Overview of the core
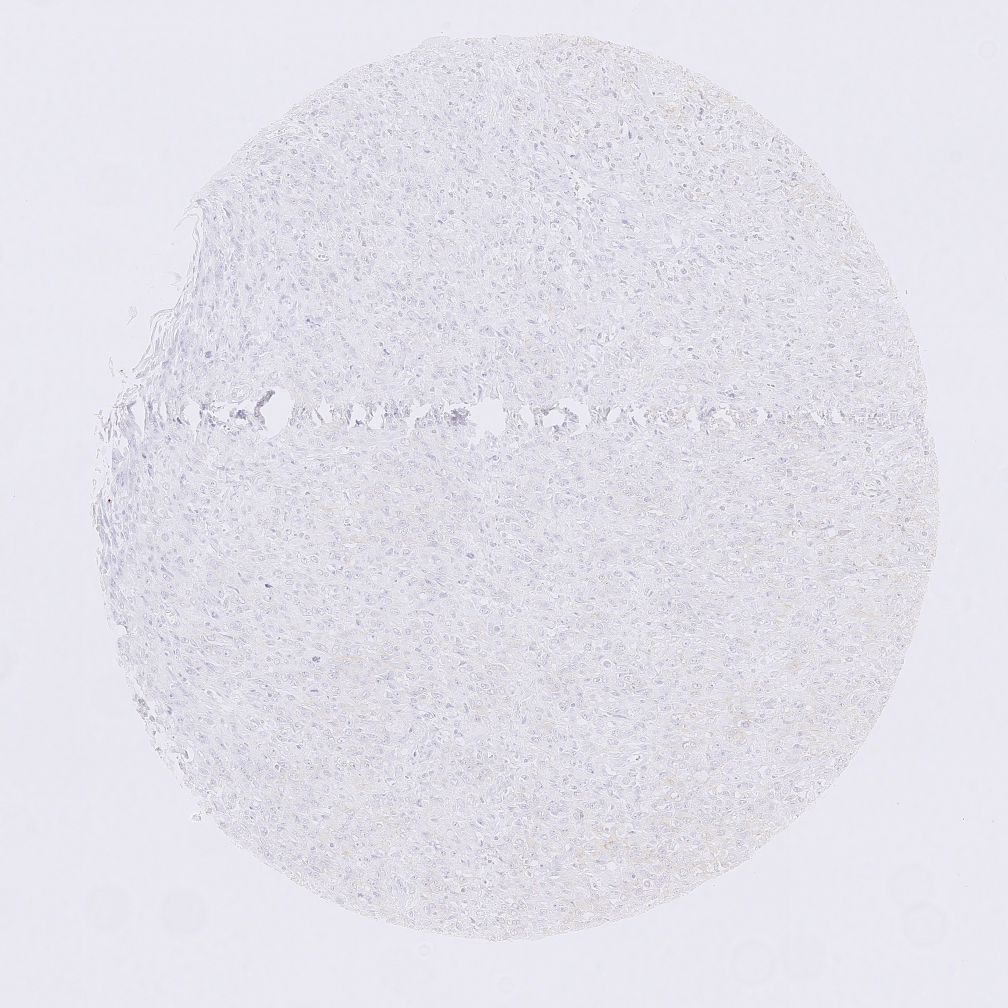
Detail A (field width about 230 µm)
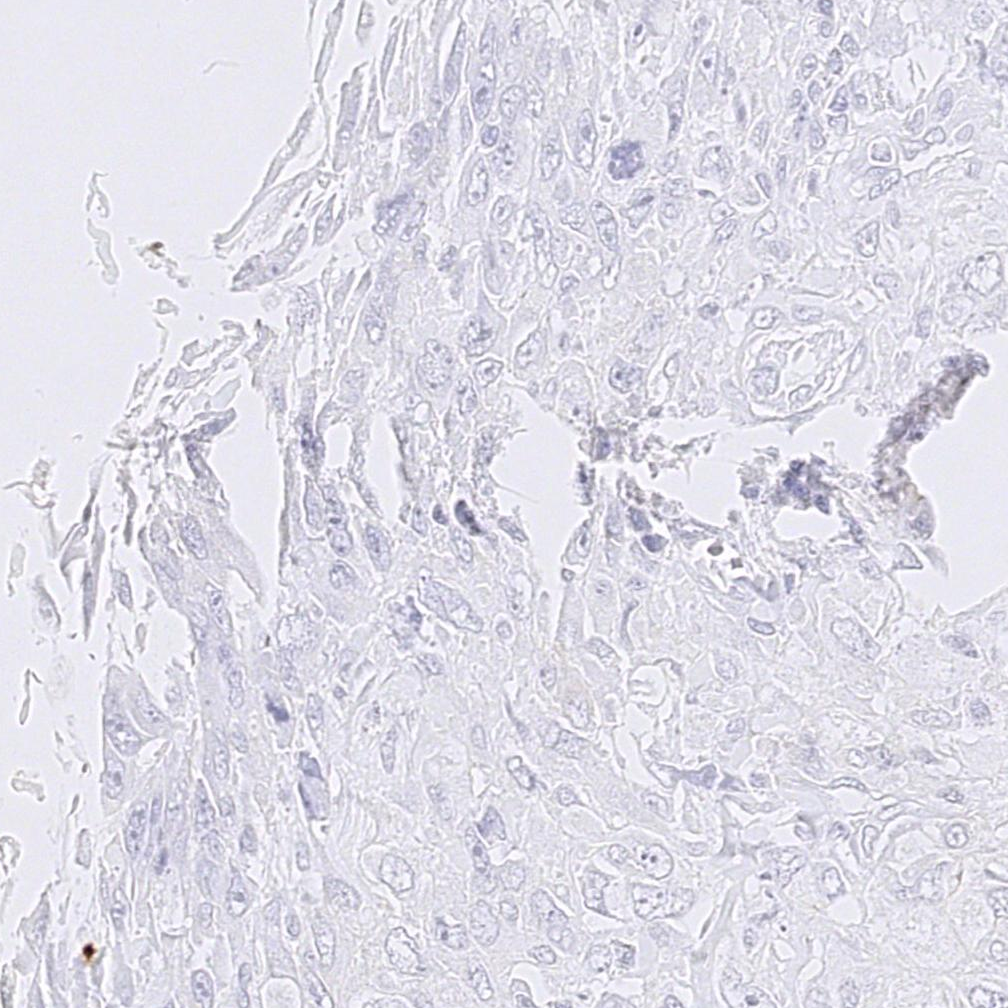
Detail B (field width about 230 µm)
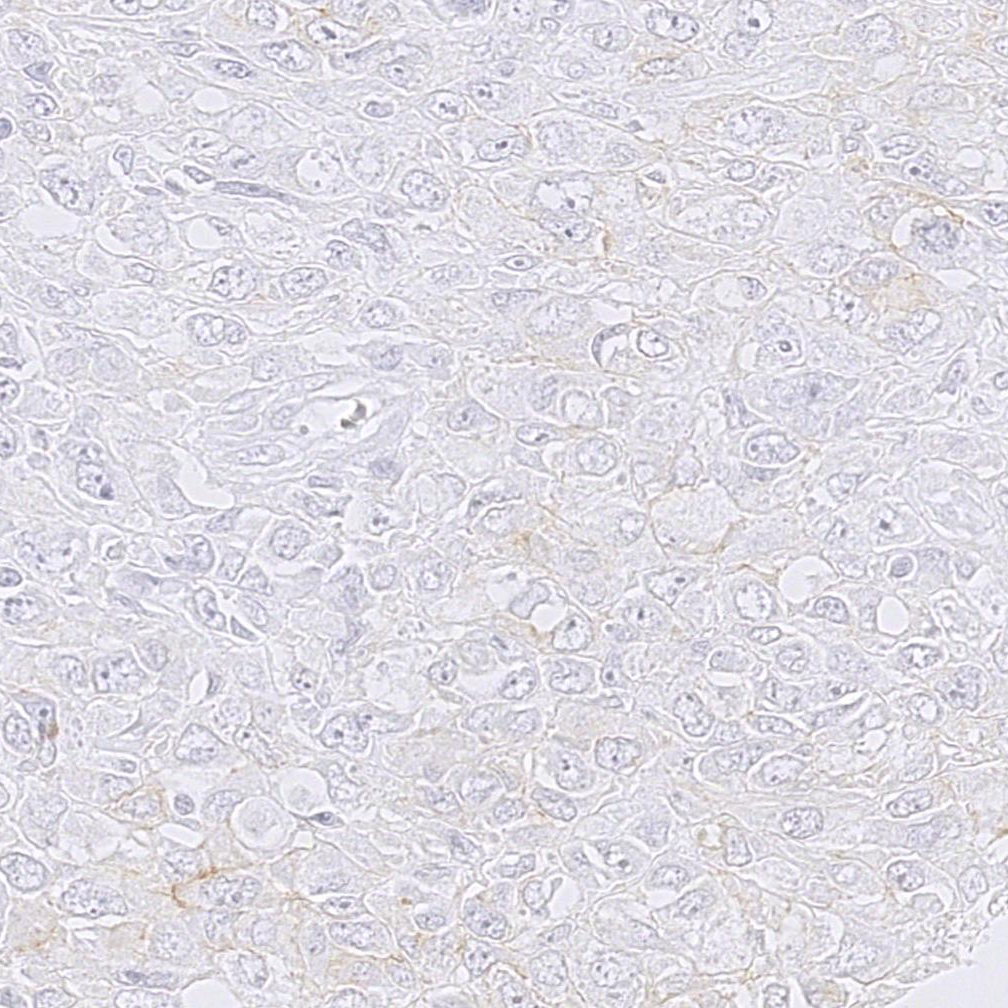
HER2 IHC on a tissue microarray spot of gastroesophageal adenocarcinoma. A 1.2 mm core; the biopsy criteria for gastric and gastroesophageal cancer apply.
IHC score: 0 (negative).